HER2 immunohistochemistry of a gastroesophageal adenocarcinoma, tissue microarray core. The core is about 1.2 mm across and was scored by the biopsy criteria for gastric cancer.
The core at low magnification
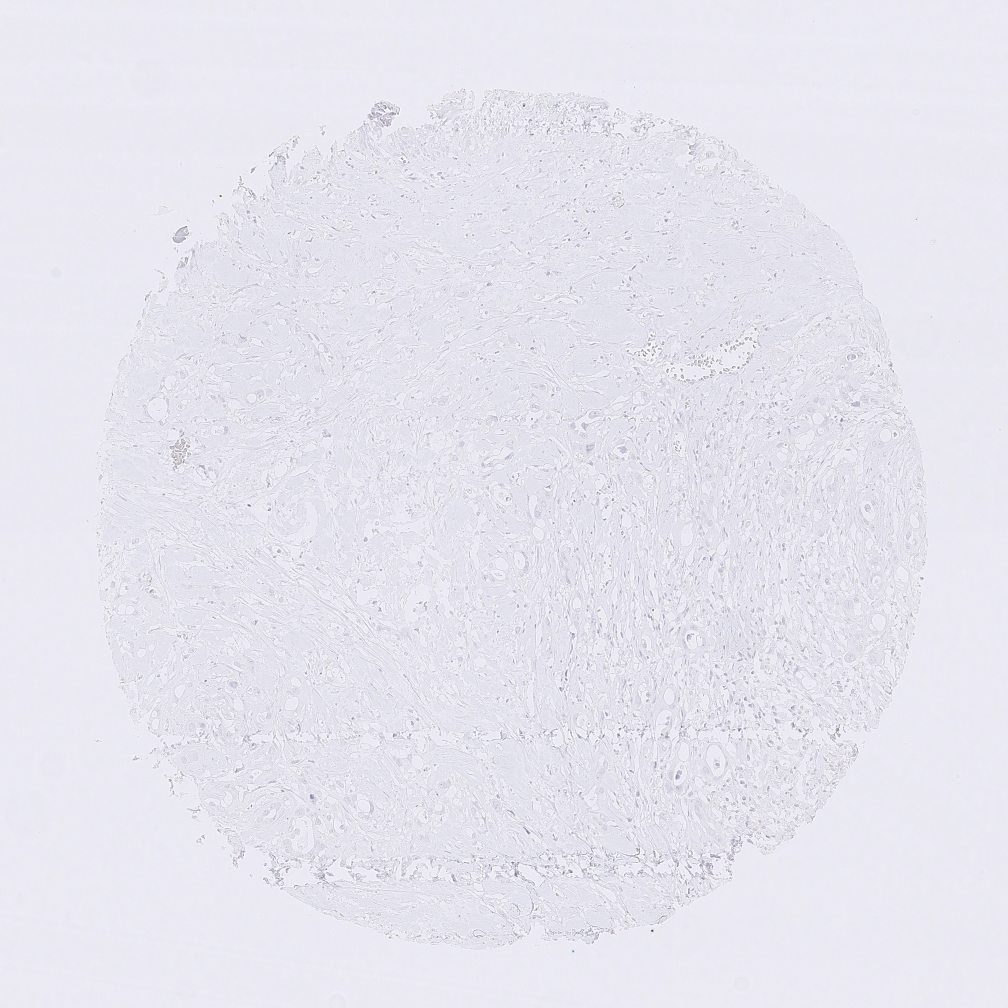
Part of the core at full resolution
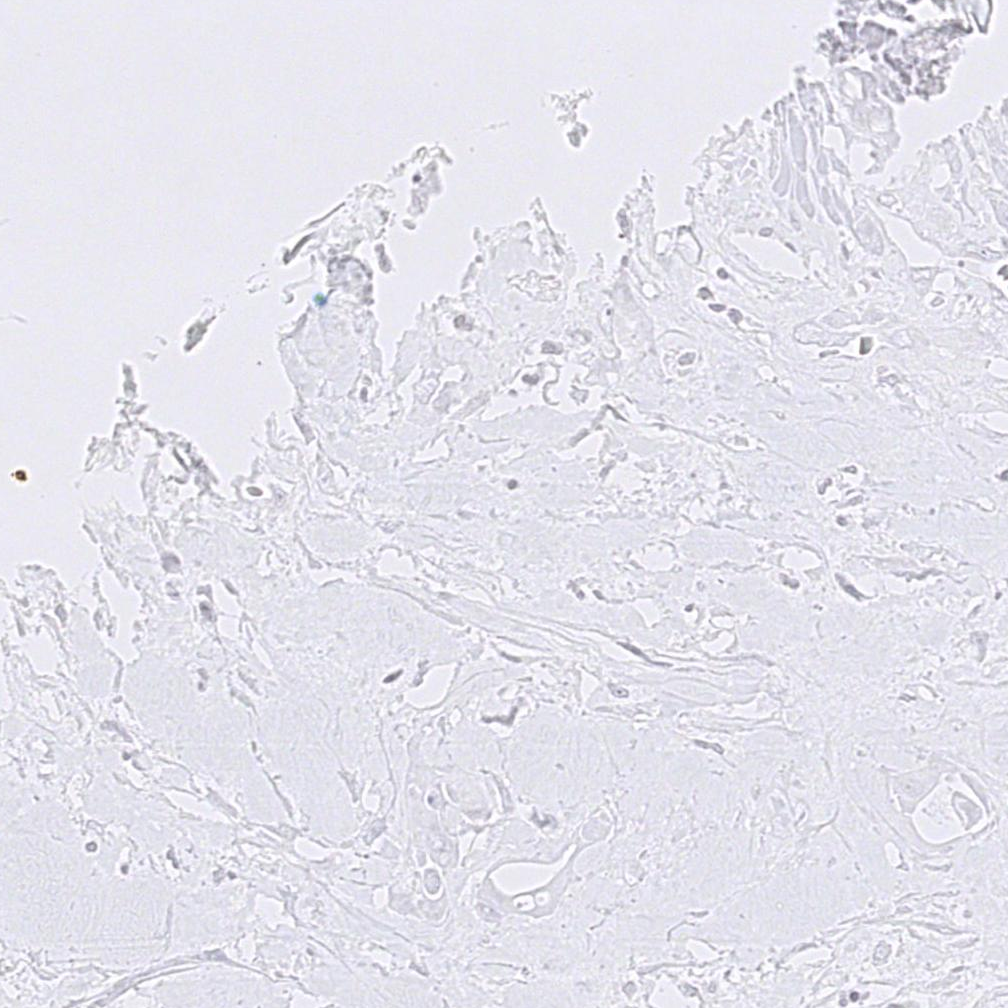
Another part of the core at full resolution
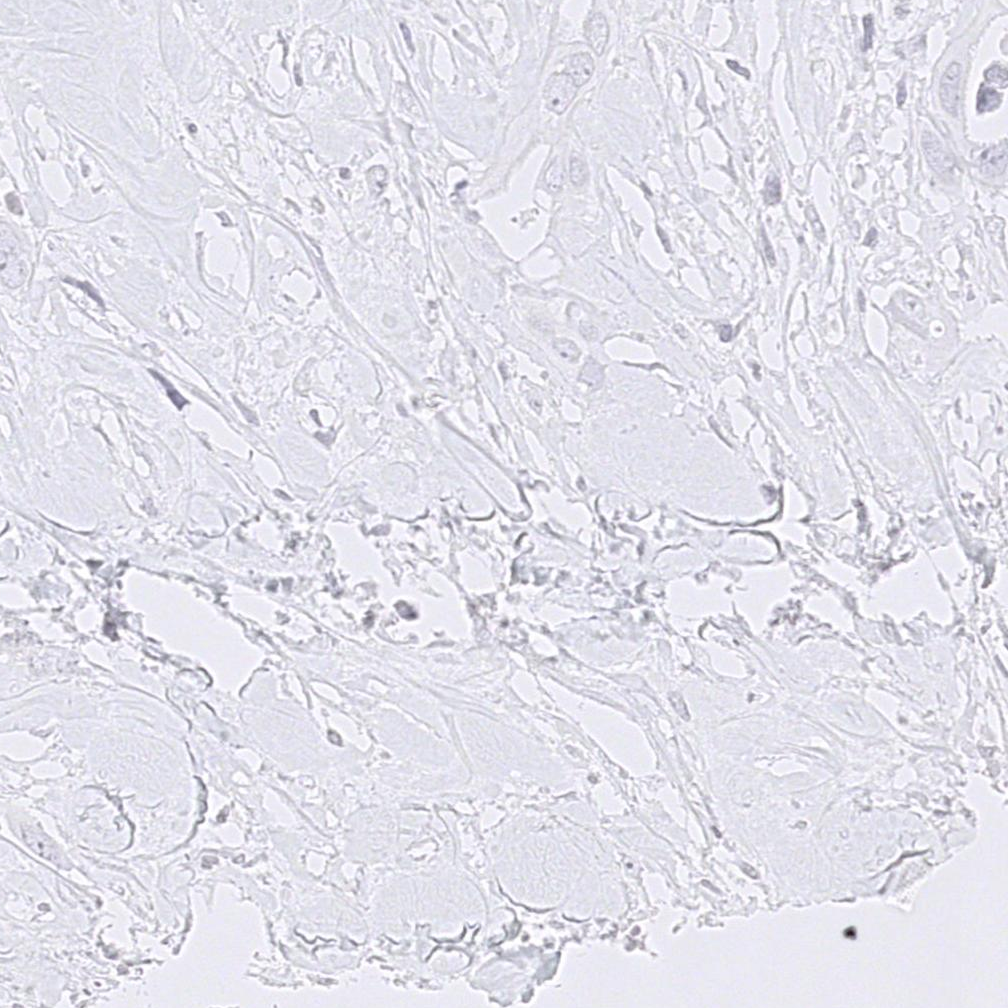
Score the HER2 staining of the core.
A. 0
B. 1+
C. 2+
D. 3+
A. 0